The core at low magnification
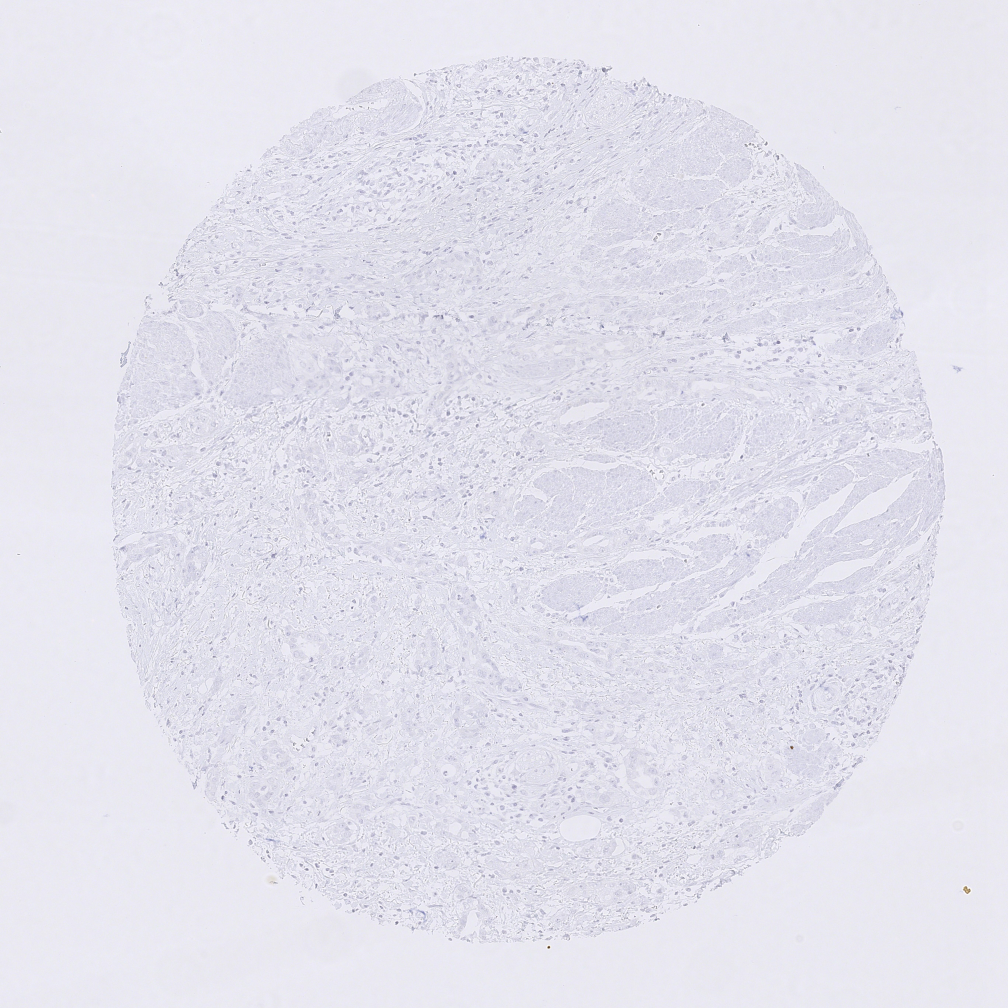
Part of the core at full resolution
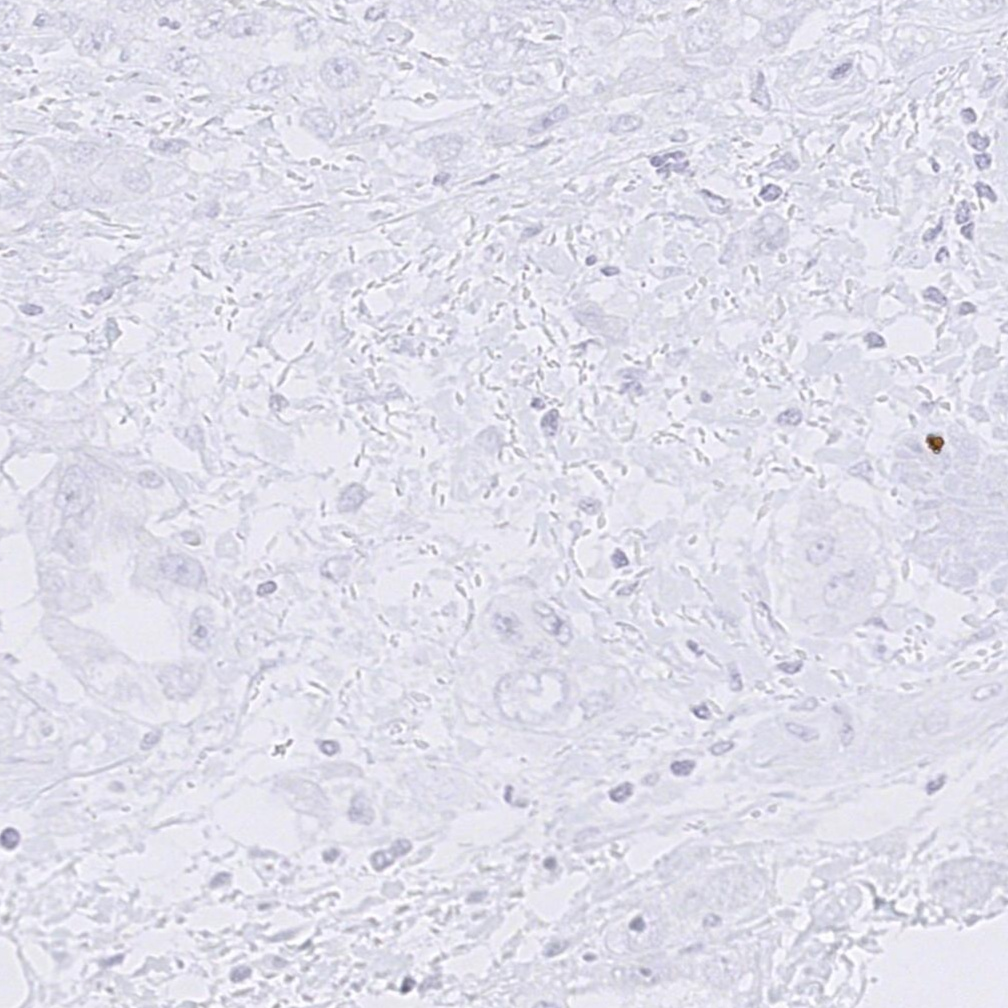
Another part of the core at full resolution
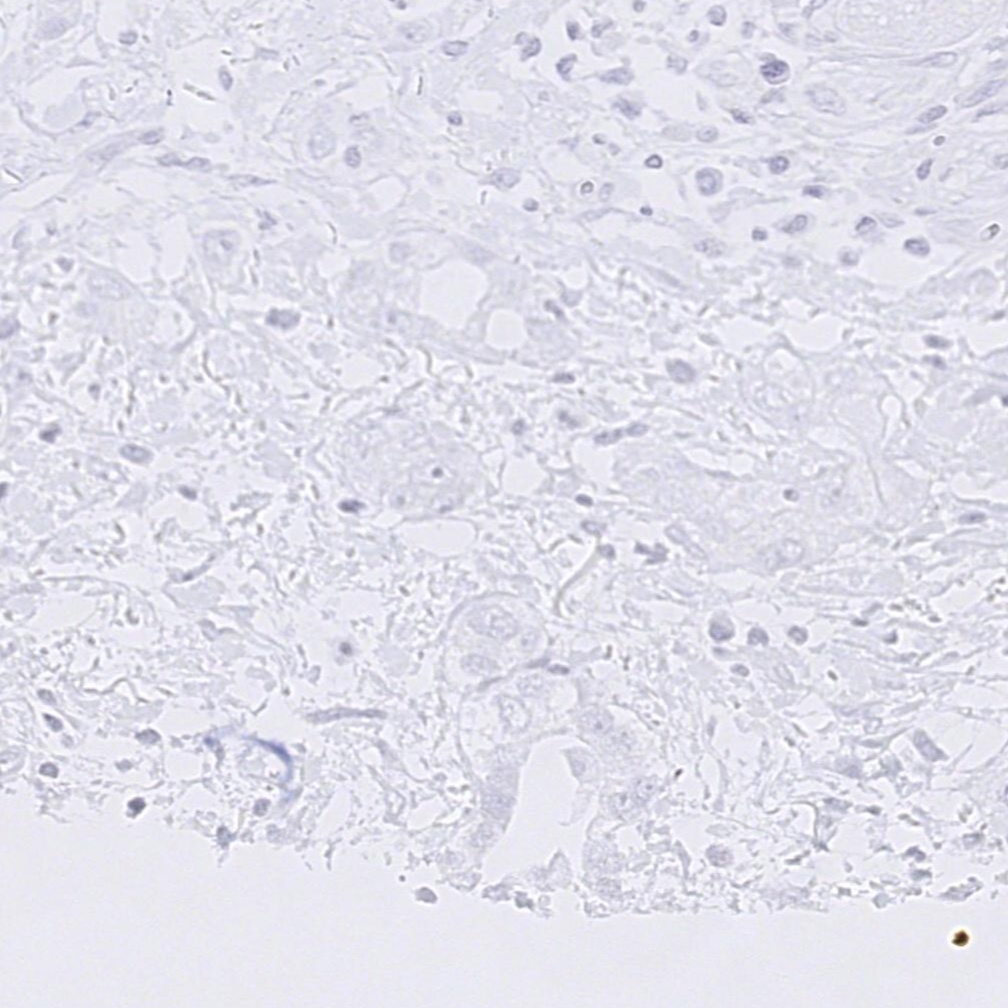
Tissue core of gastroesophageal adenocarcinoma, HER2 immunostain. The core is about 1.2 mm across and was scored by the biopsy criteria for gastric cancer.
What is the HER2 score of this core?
Negative for HER2 by immunohistochemistry (score 0).